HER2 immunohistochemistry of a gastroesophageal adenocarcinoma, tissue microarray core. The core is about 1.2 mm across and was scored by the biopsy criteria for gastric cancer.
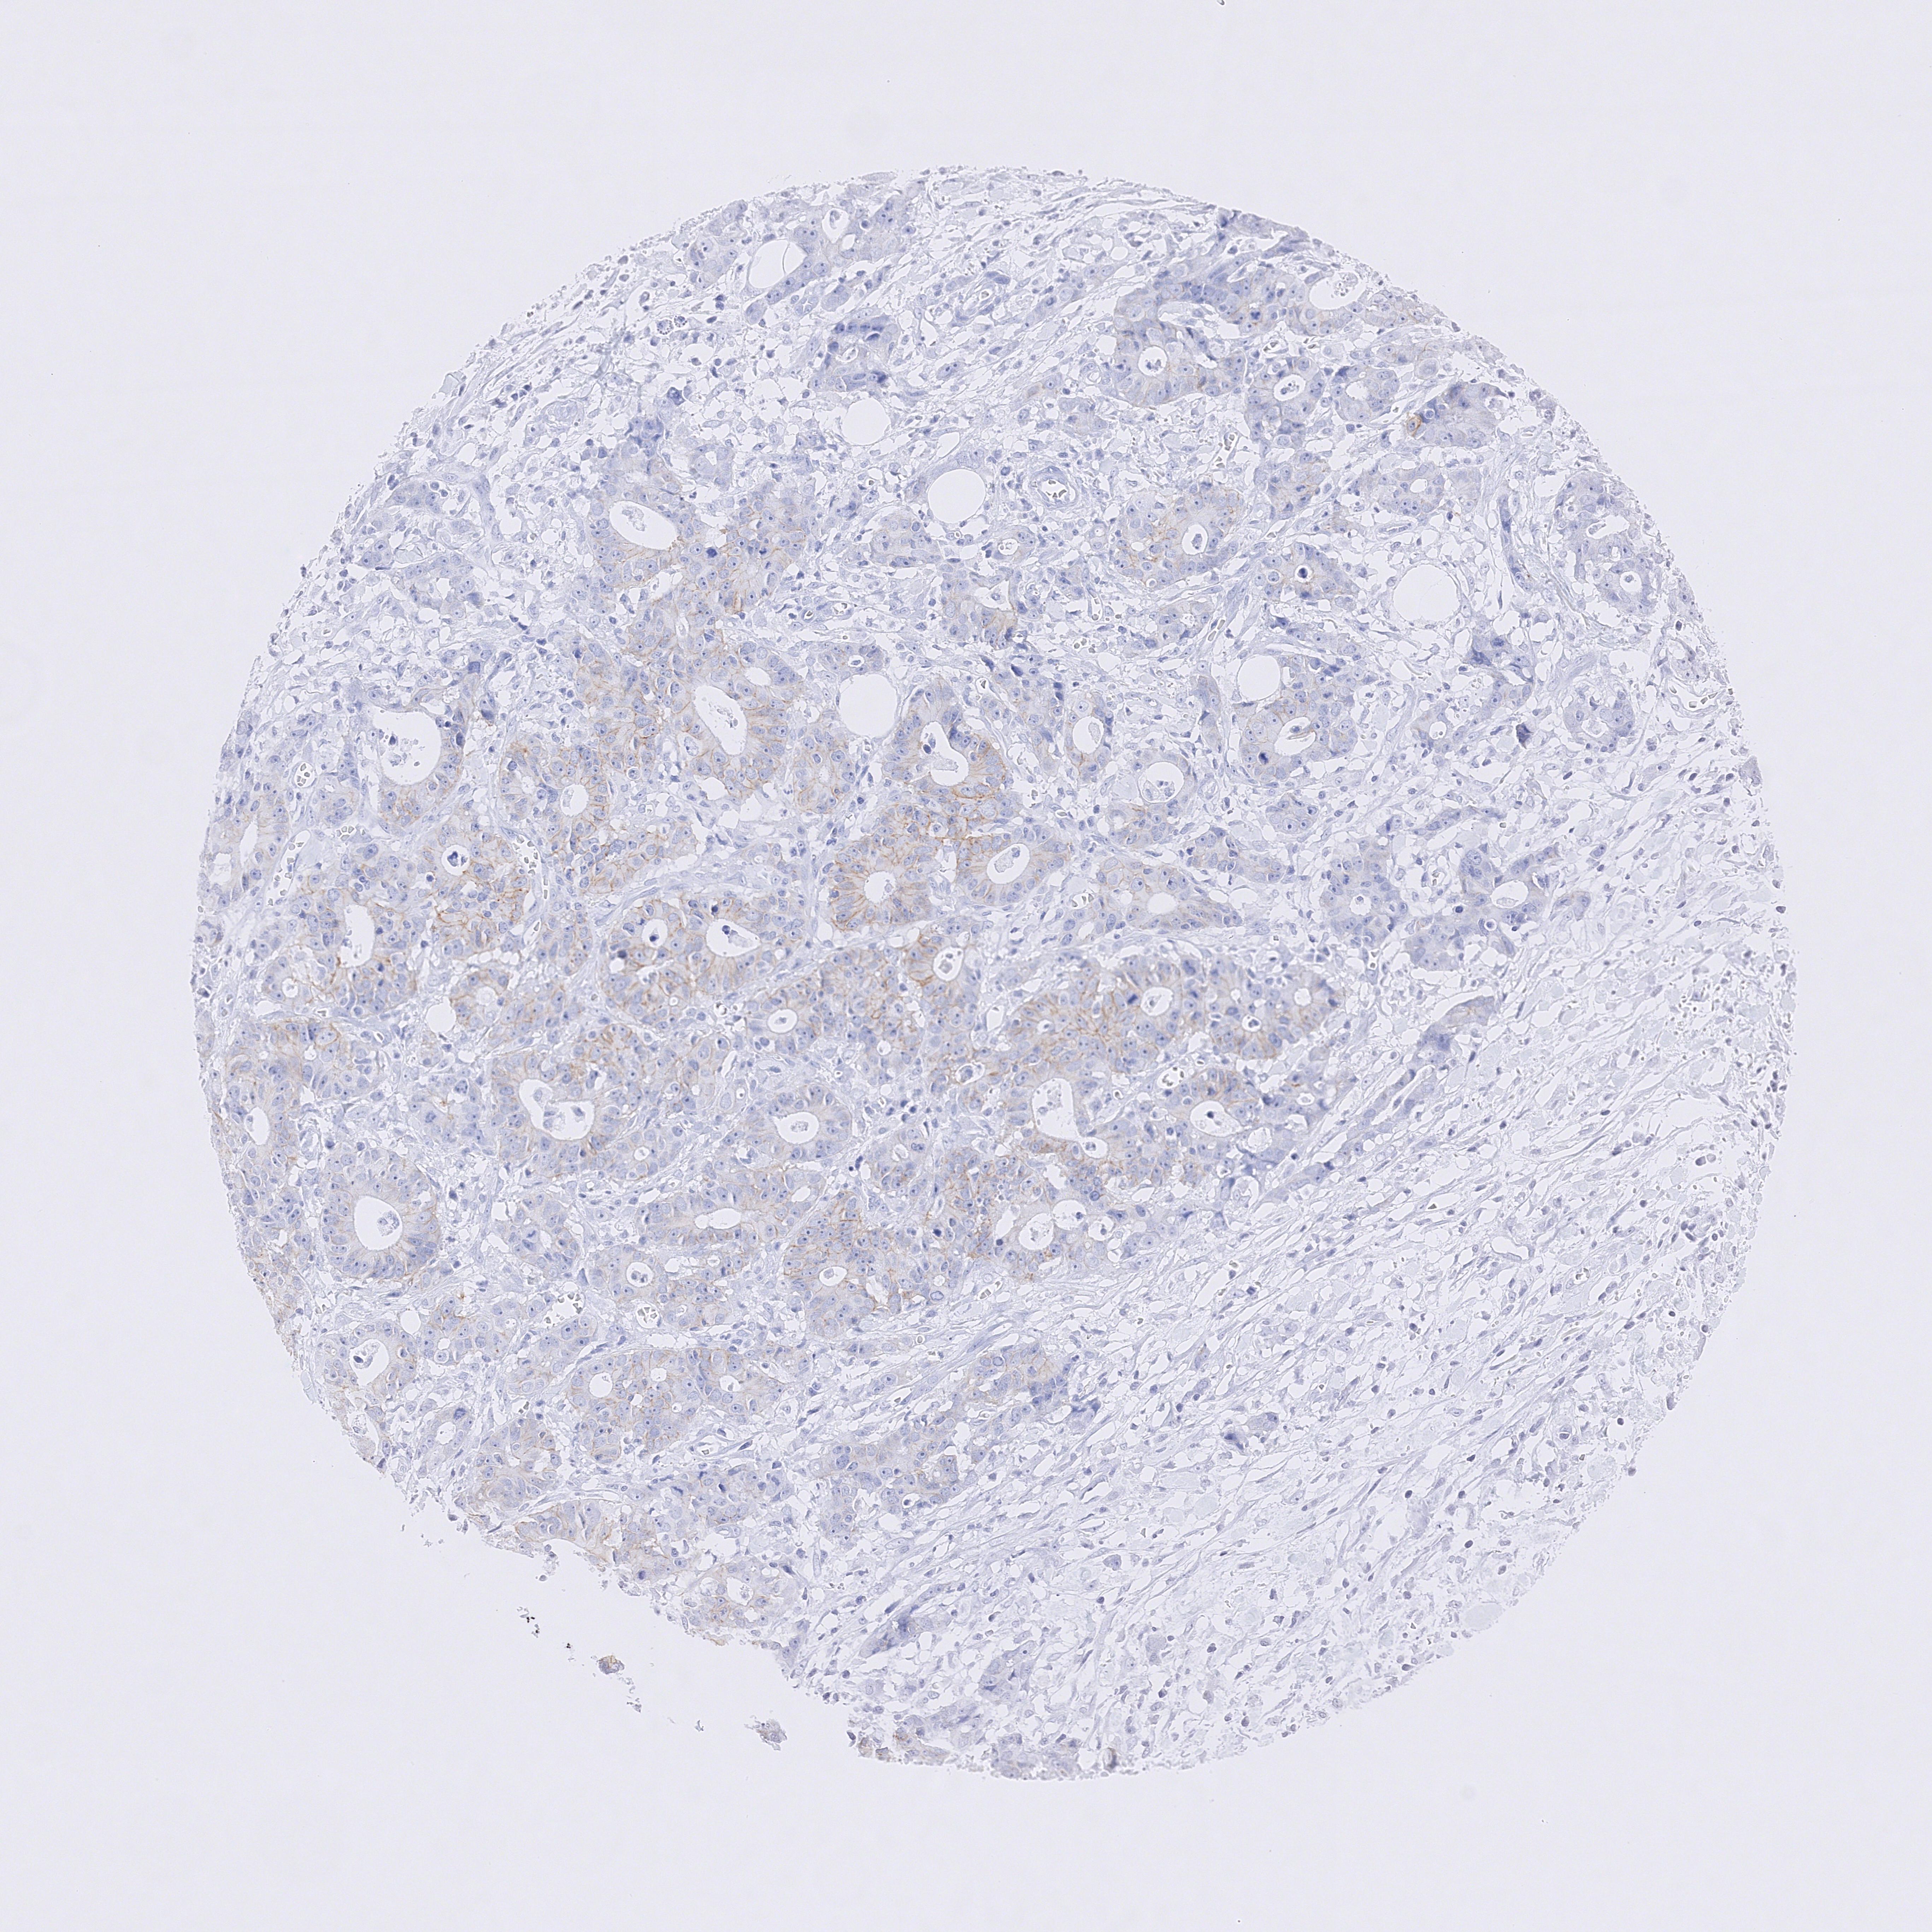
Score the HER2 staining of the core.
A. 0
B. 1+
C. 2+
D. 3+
C. 2+
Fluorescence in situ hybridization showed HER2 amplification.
IHC 2+ with this result gives a final HER2 status of positive.